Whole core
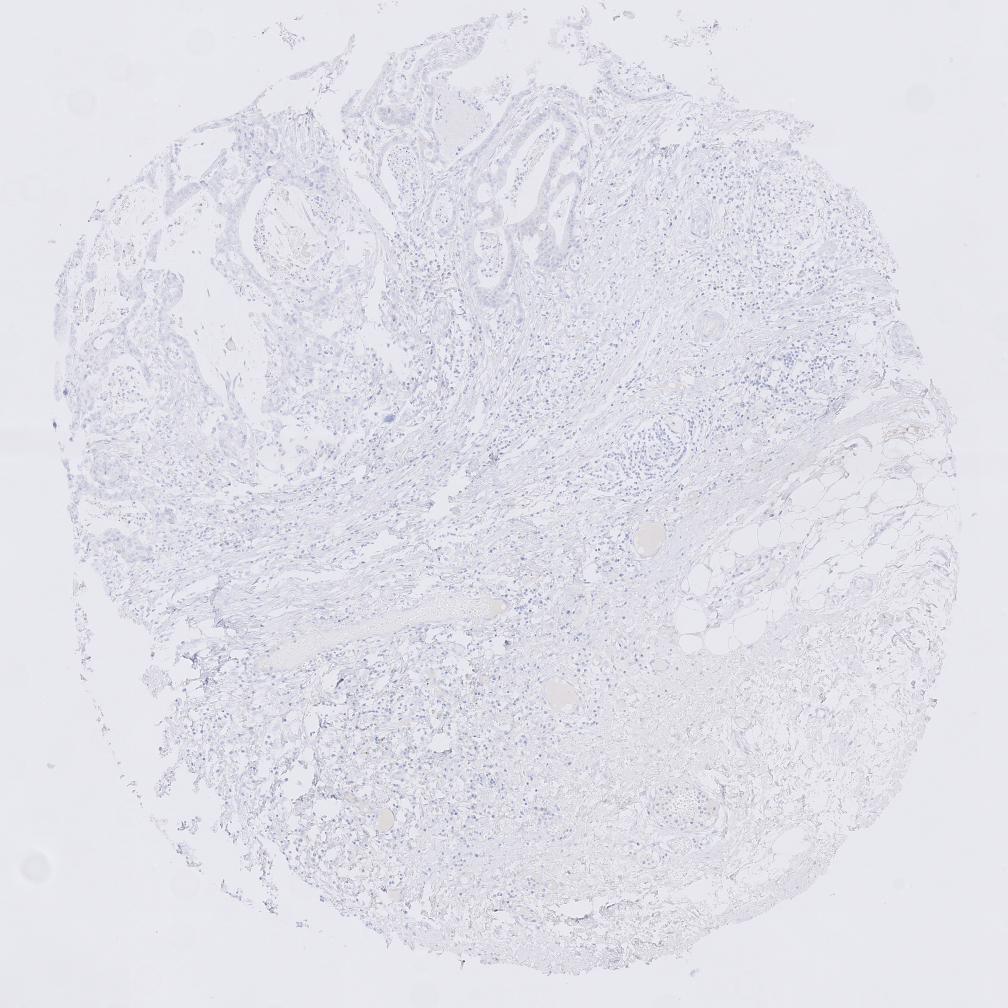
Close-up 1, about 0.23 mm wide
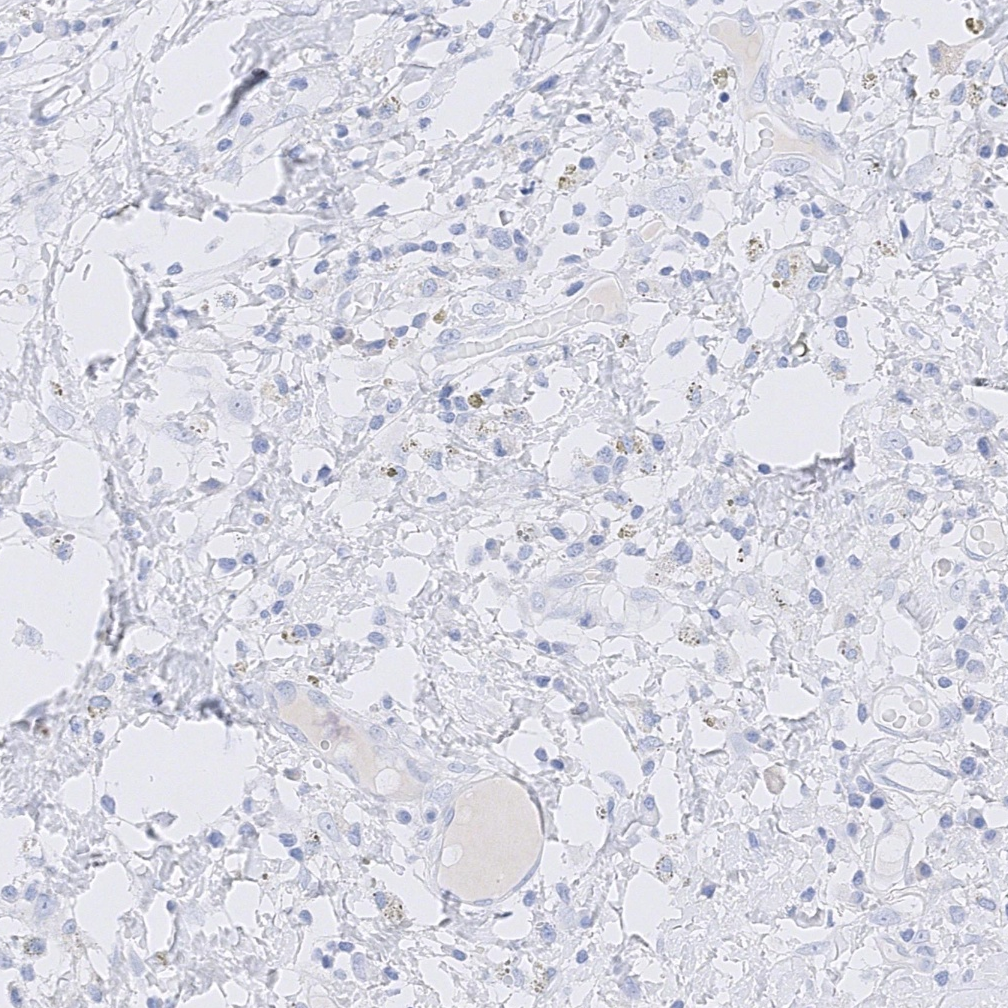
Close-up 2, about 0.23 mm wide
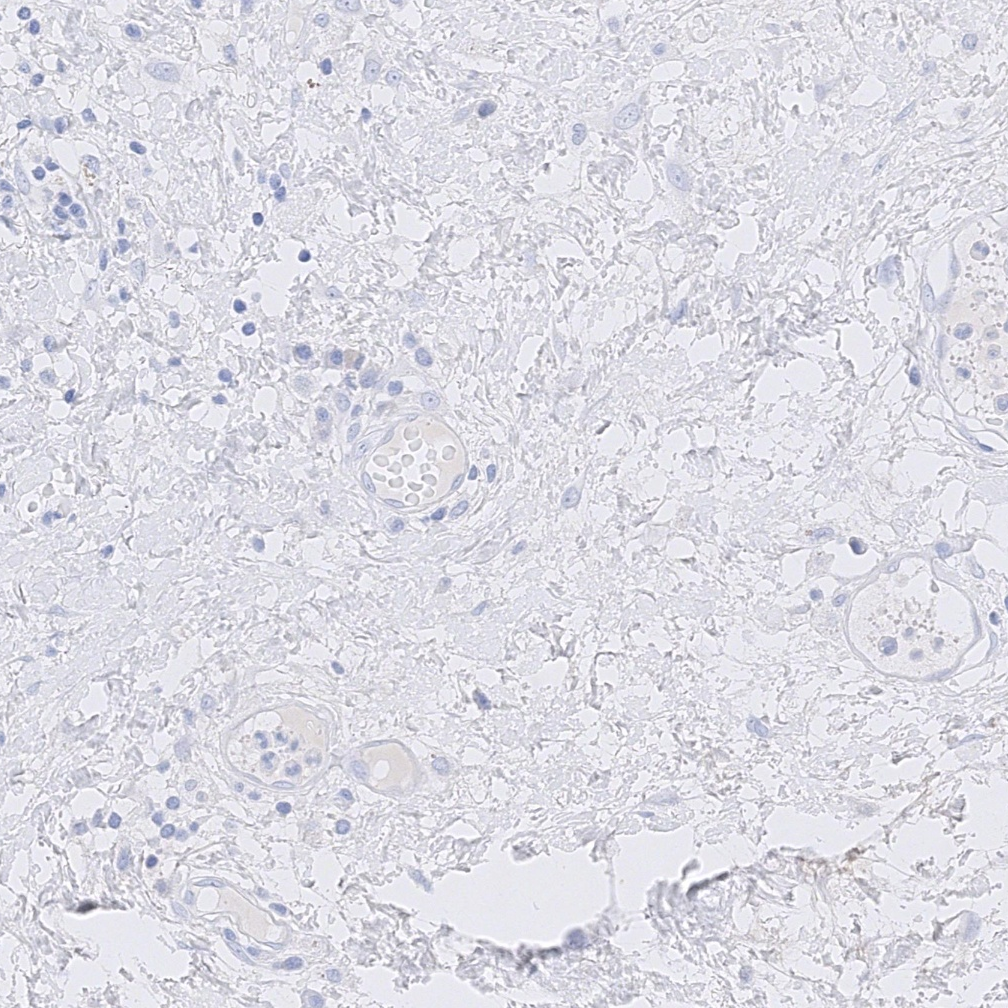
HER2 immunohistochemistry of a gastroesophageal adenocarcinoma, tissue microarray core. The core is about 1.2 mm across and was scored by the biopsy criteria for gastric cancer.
The core is HER2-negative.